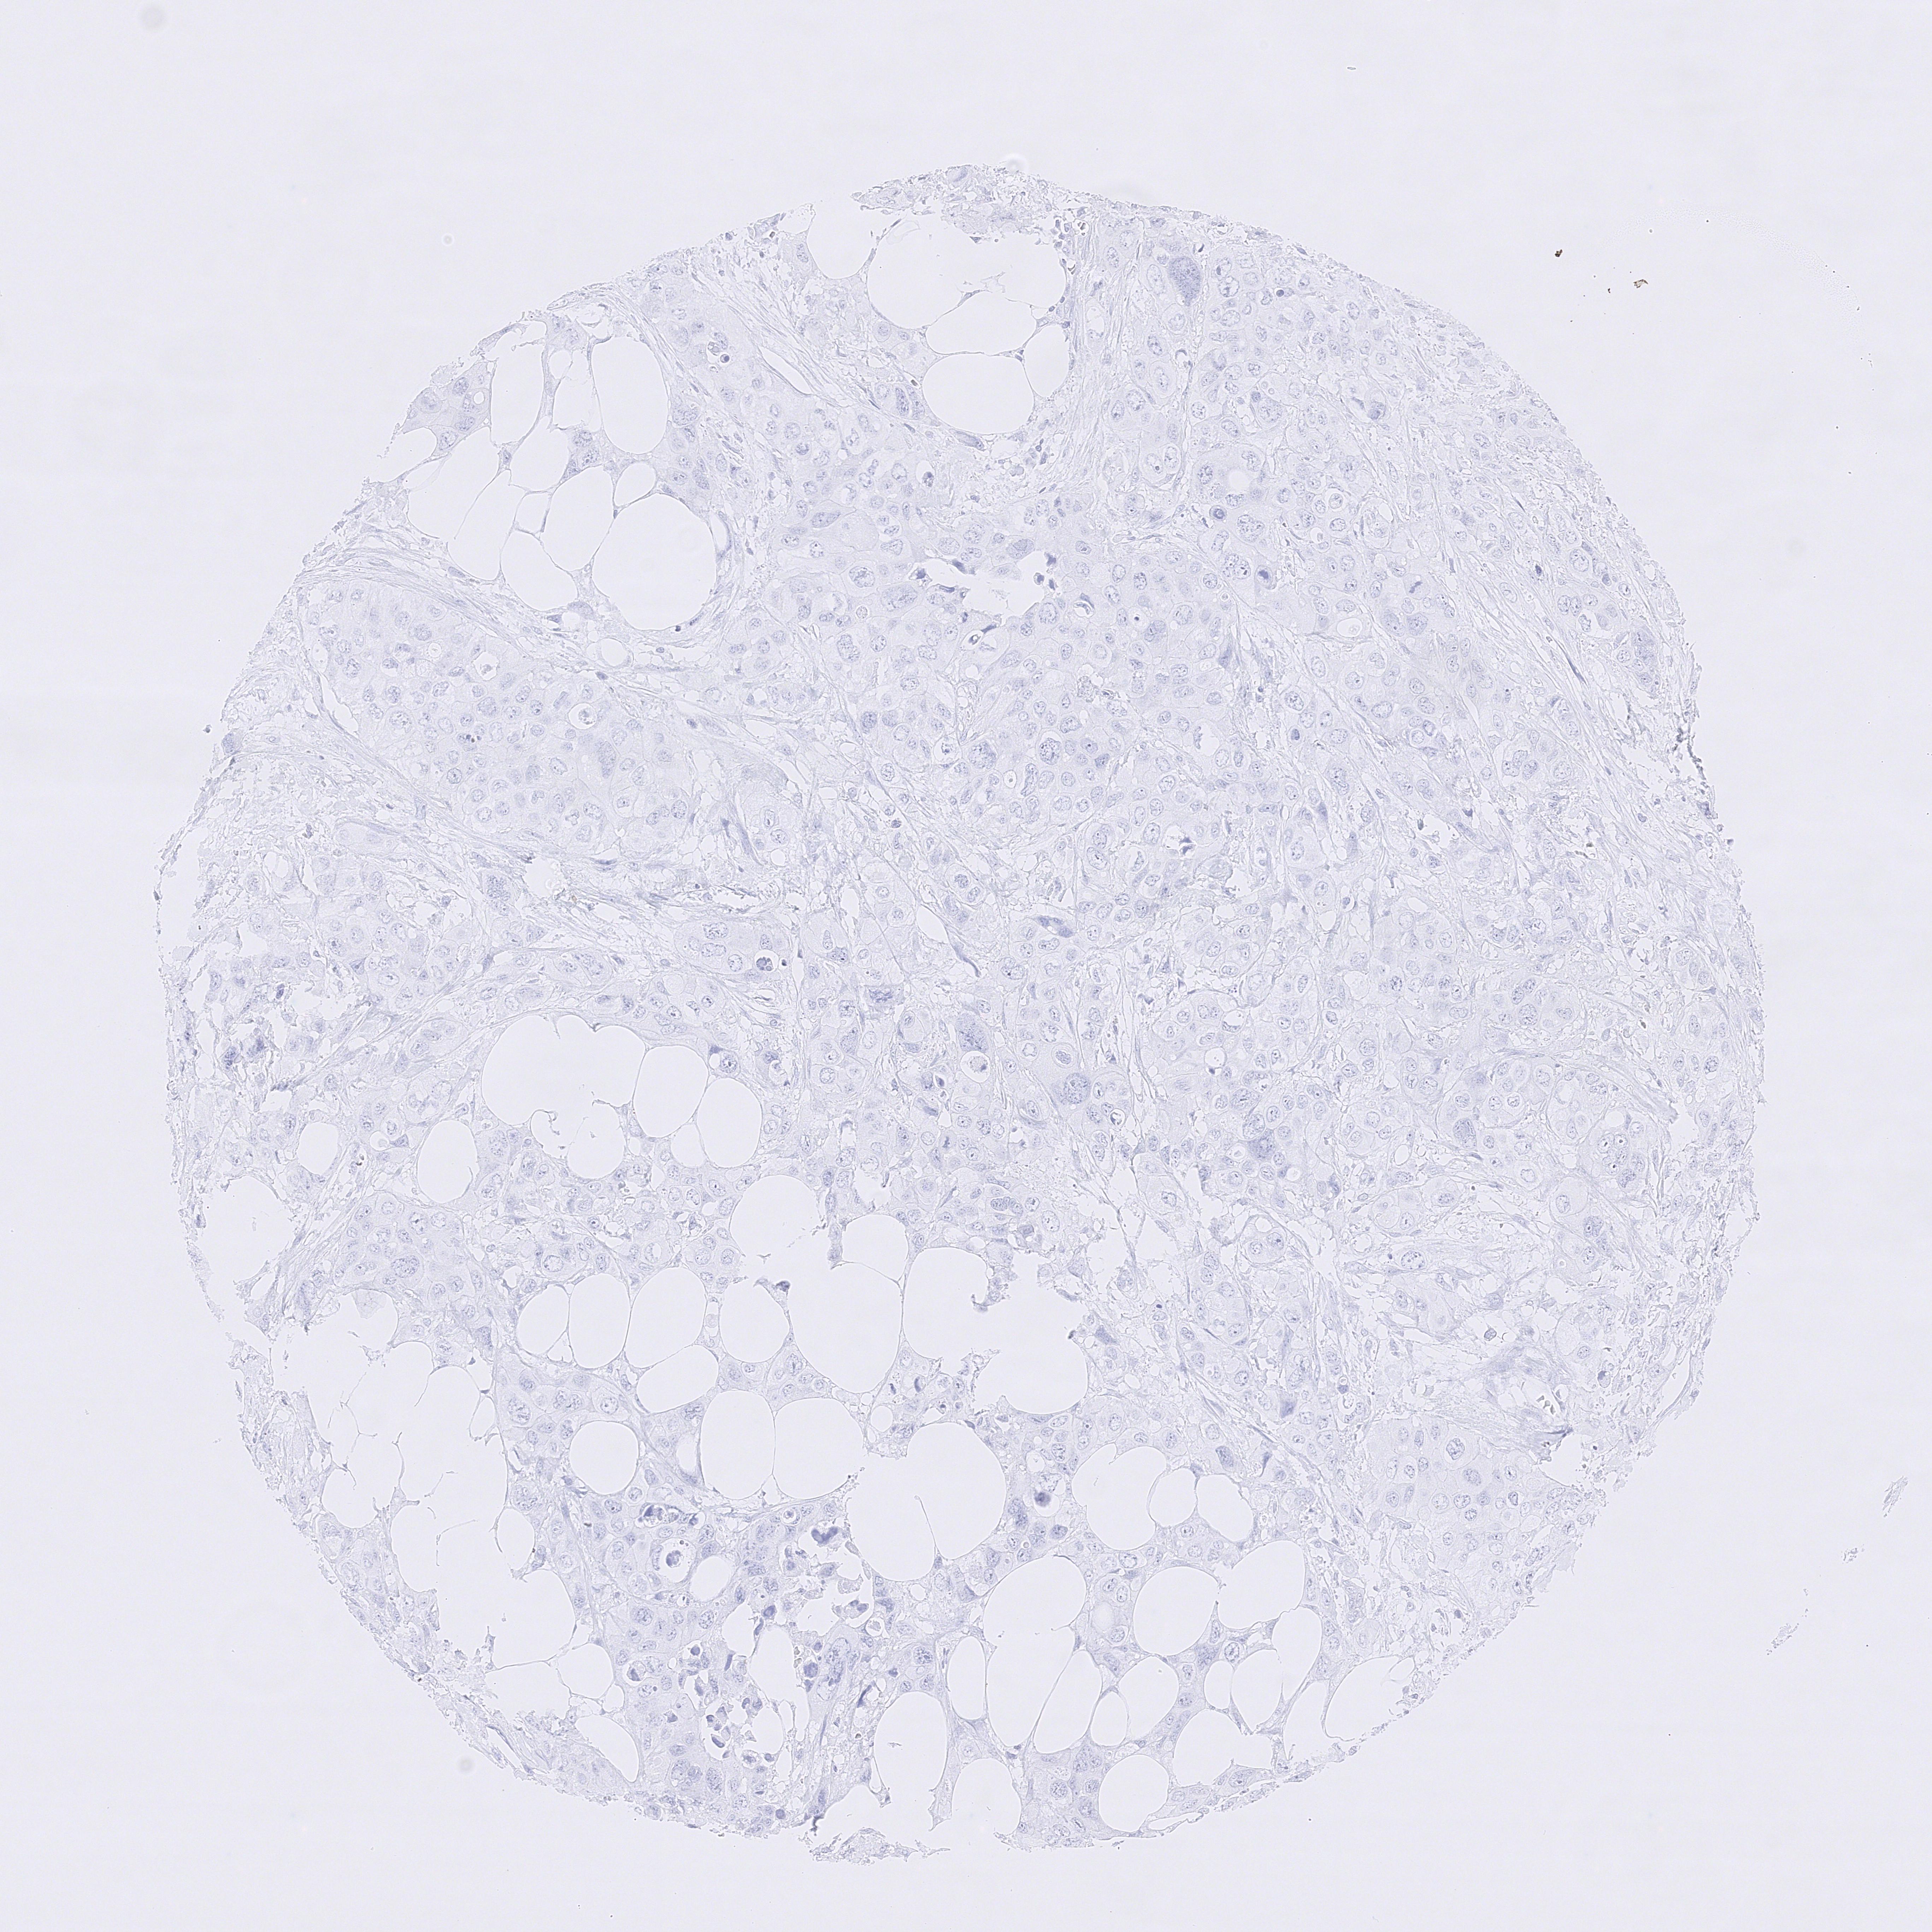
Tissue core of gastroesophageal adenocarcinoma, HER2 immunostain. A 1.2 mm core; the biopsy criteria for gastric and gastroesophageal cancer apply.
HER2 score: 0
Interpretation: negative